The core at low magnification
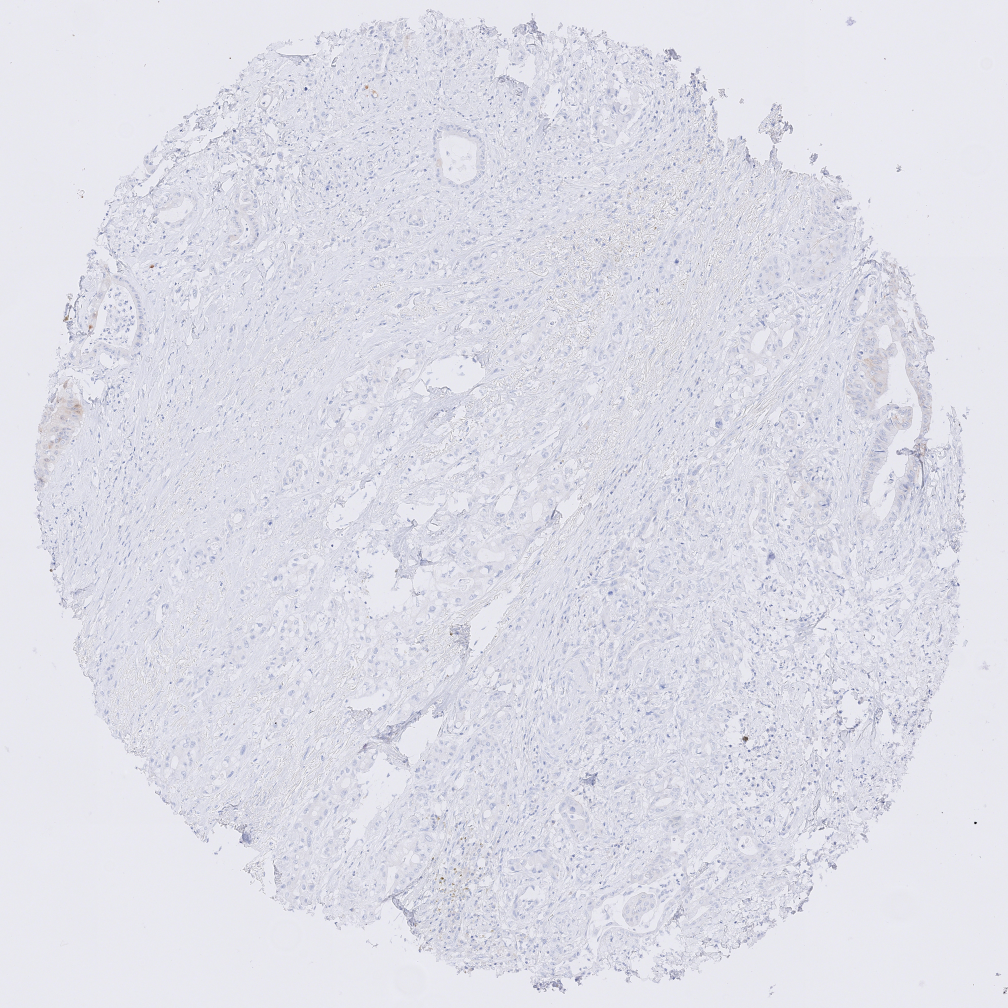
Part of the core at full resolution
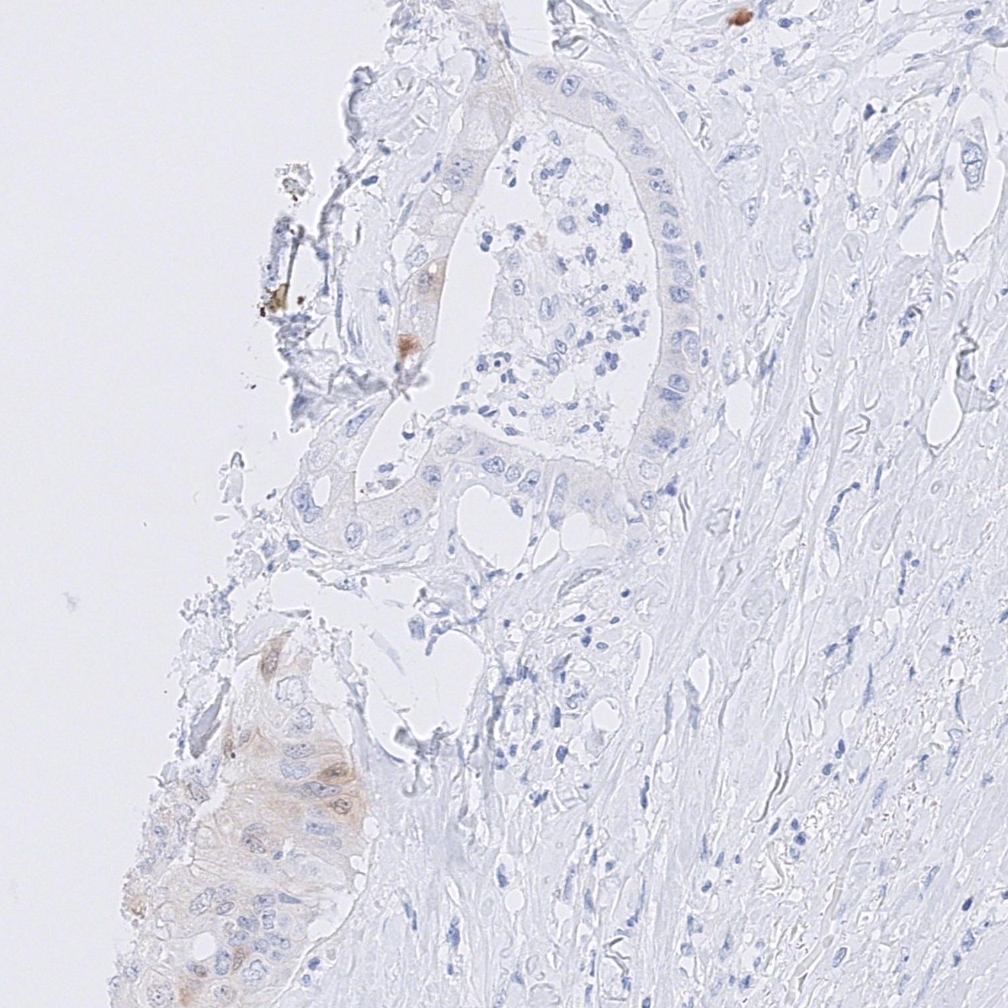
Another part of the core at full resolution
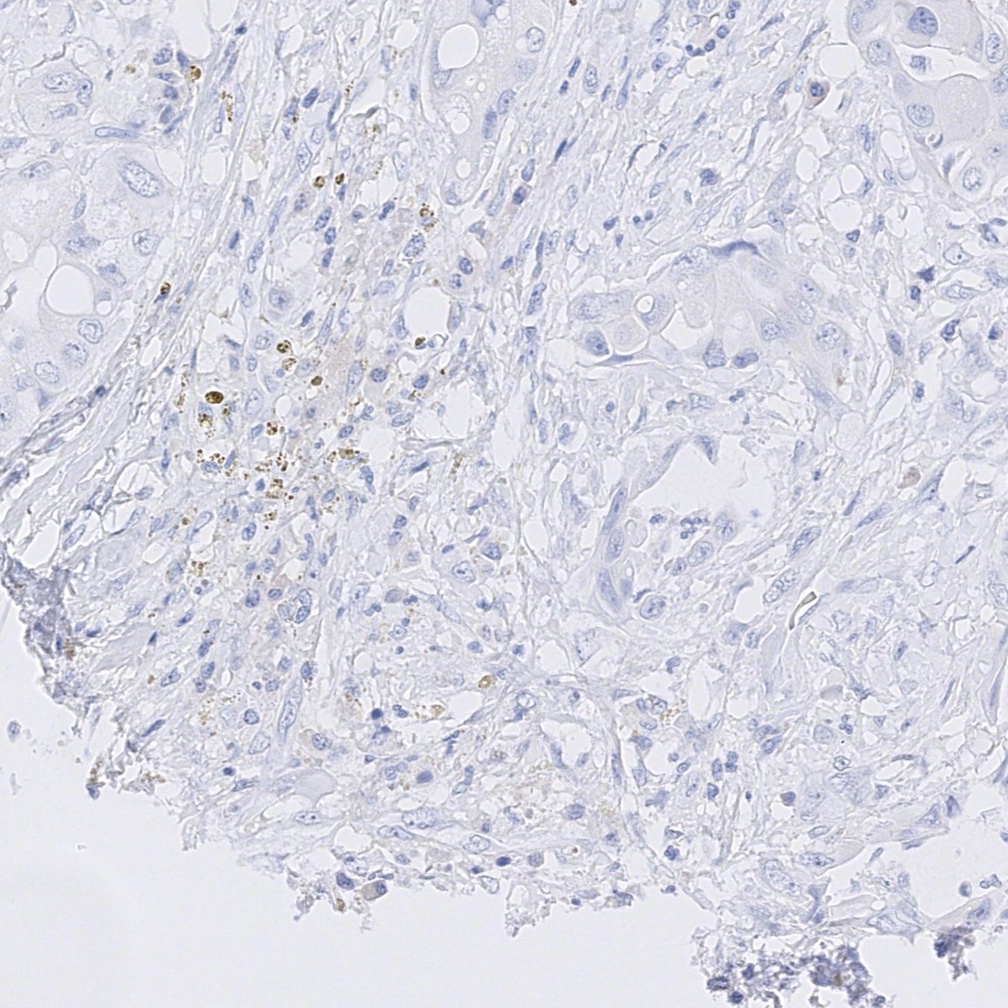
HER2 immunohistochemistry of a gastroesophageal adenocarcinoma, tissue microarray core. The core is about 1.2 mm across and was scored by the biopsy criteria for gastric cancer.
{"her2_status": "negative"}